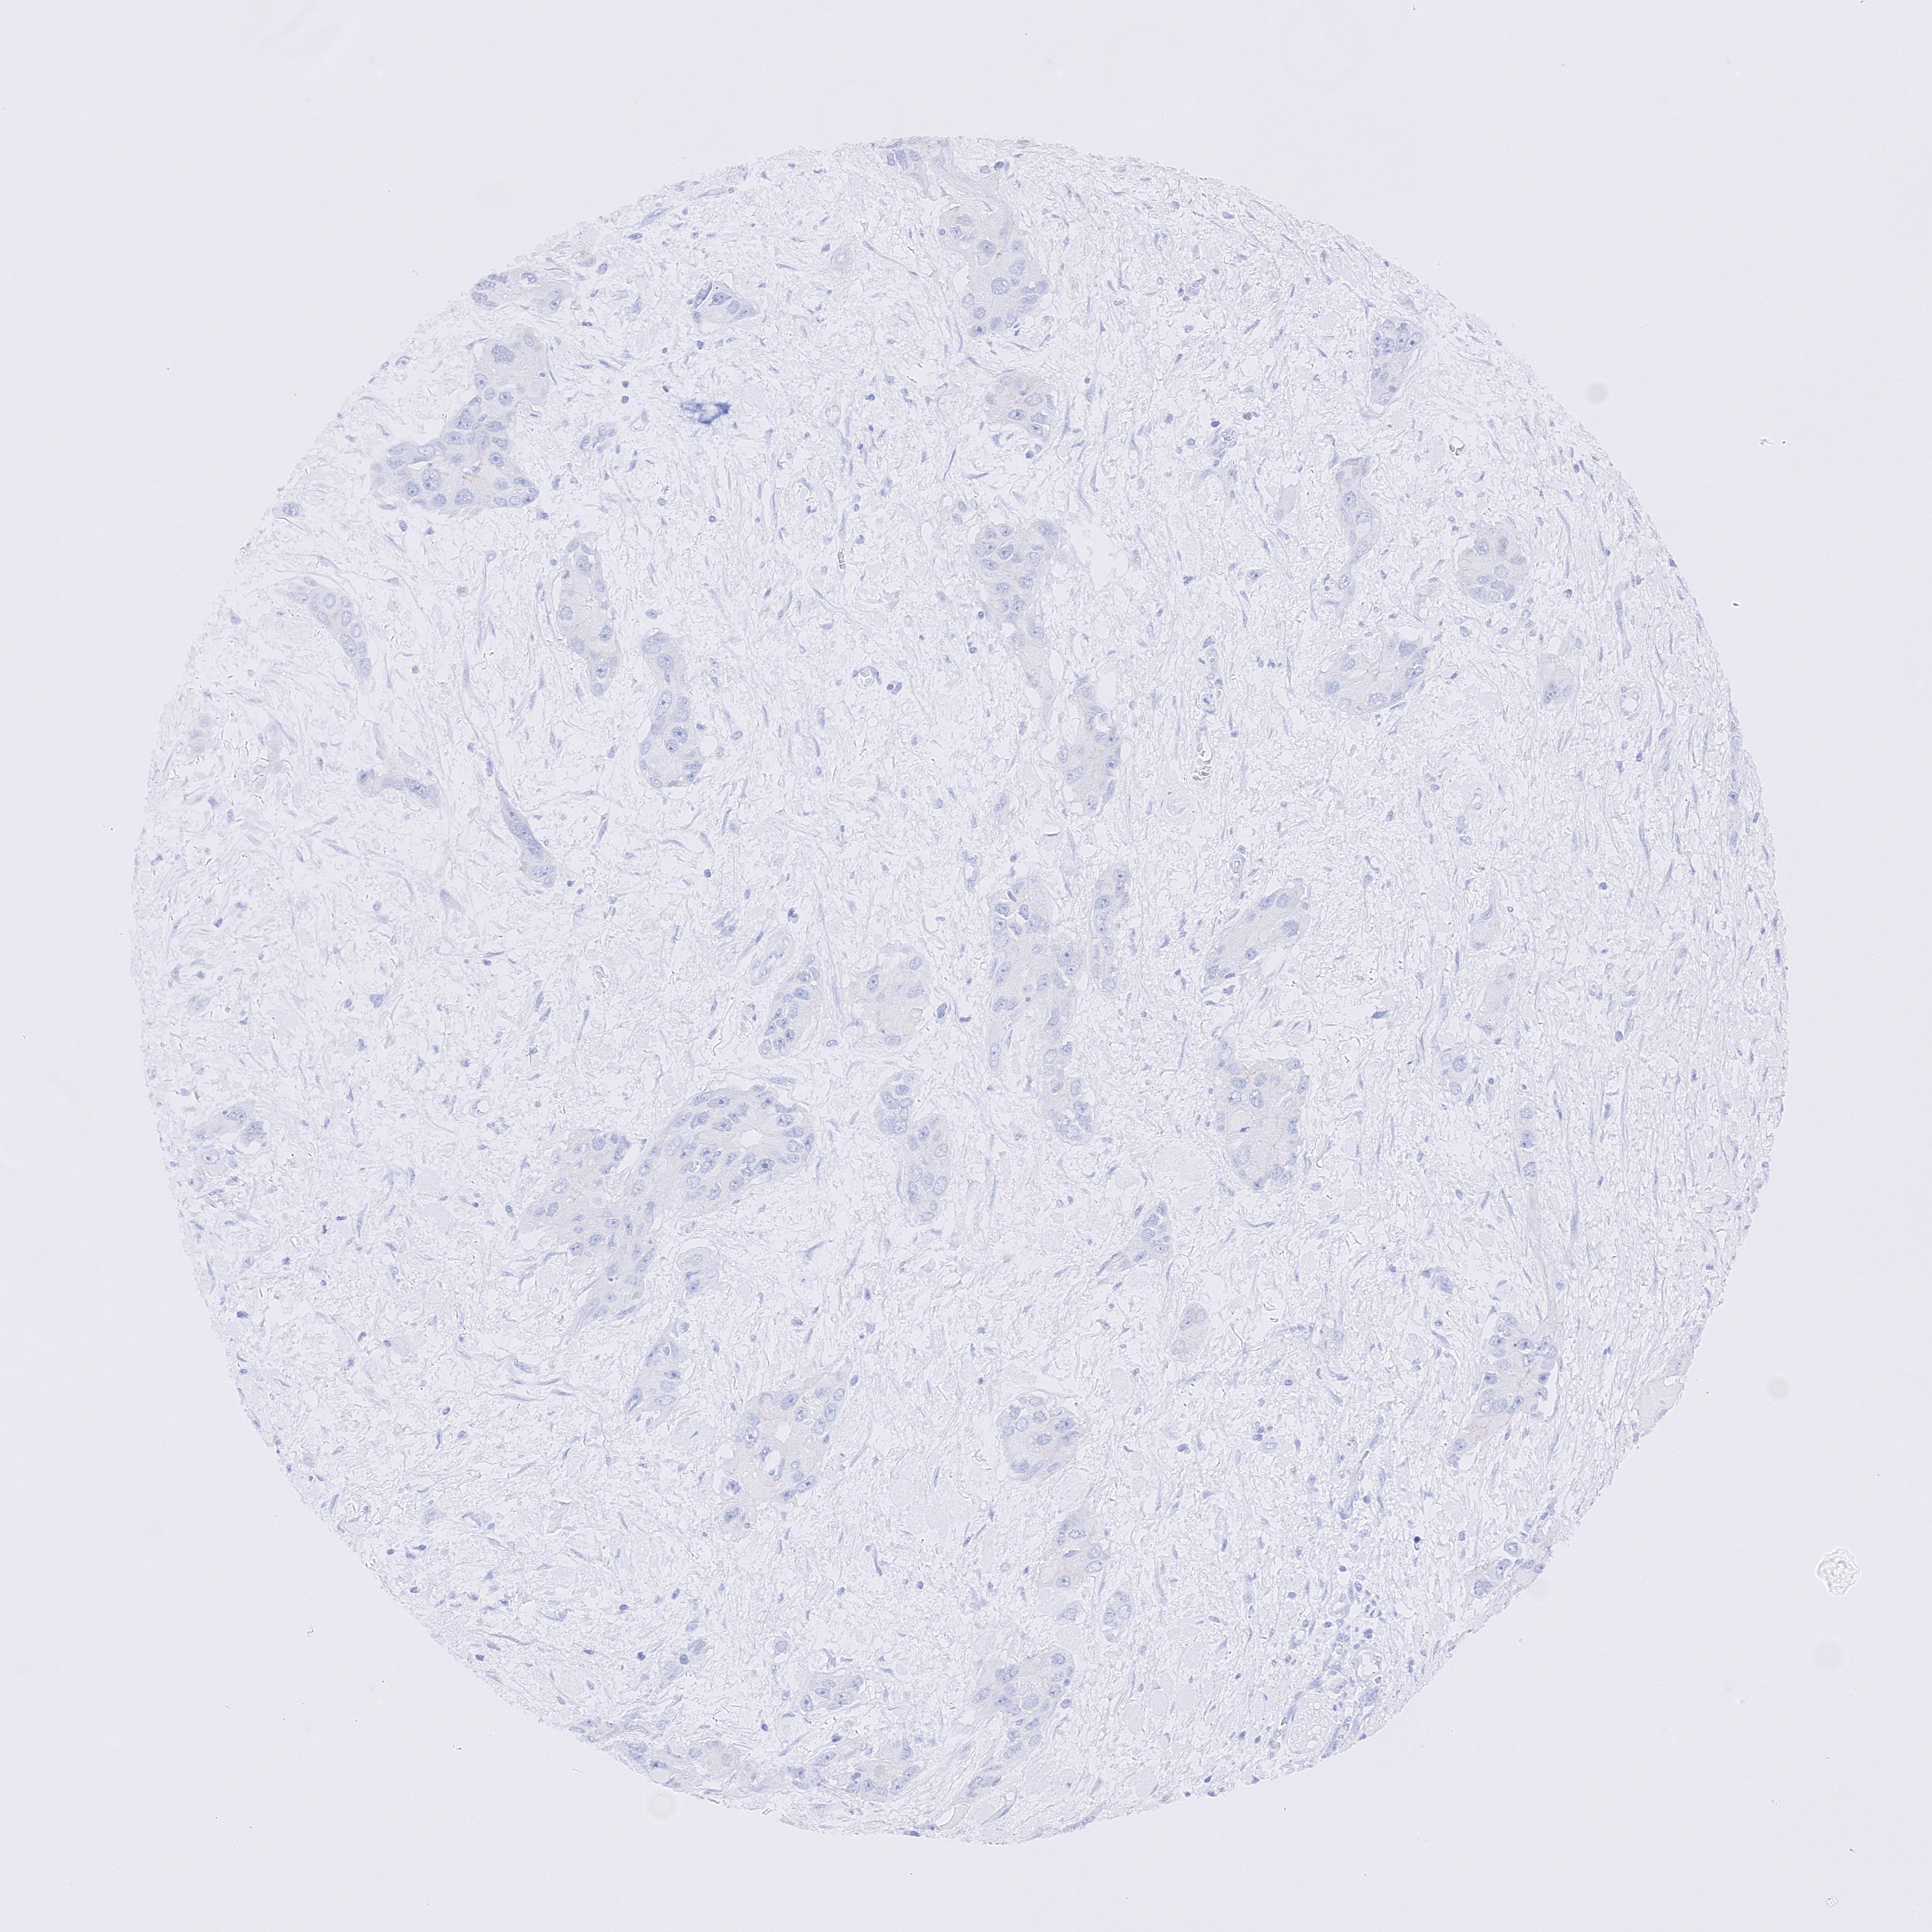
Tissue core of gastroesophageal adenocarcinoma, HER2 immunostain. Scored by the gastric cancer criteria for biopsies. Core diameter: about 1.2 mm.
HER2 IHC score: 0, negative. This score means no group of 5 or more tumor cells with membrane staining.